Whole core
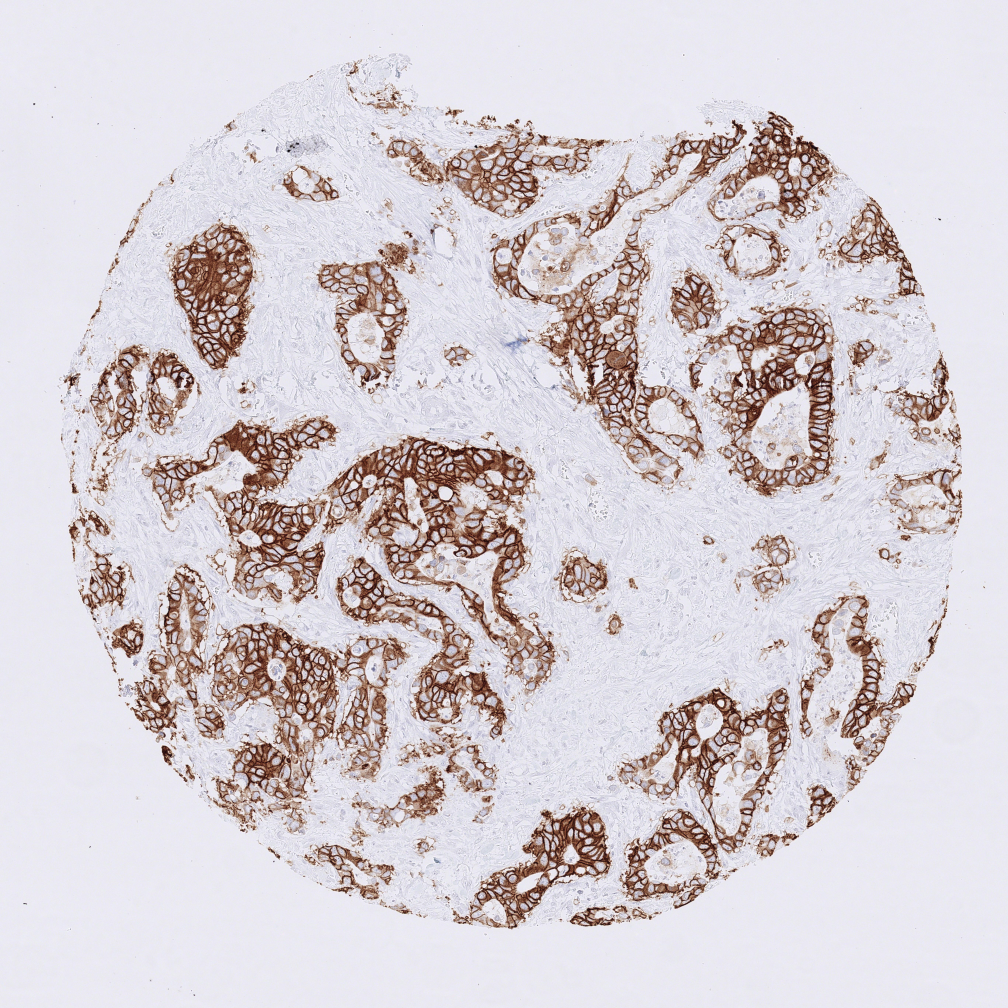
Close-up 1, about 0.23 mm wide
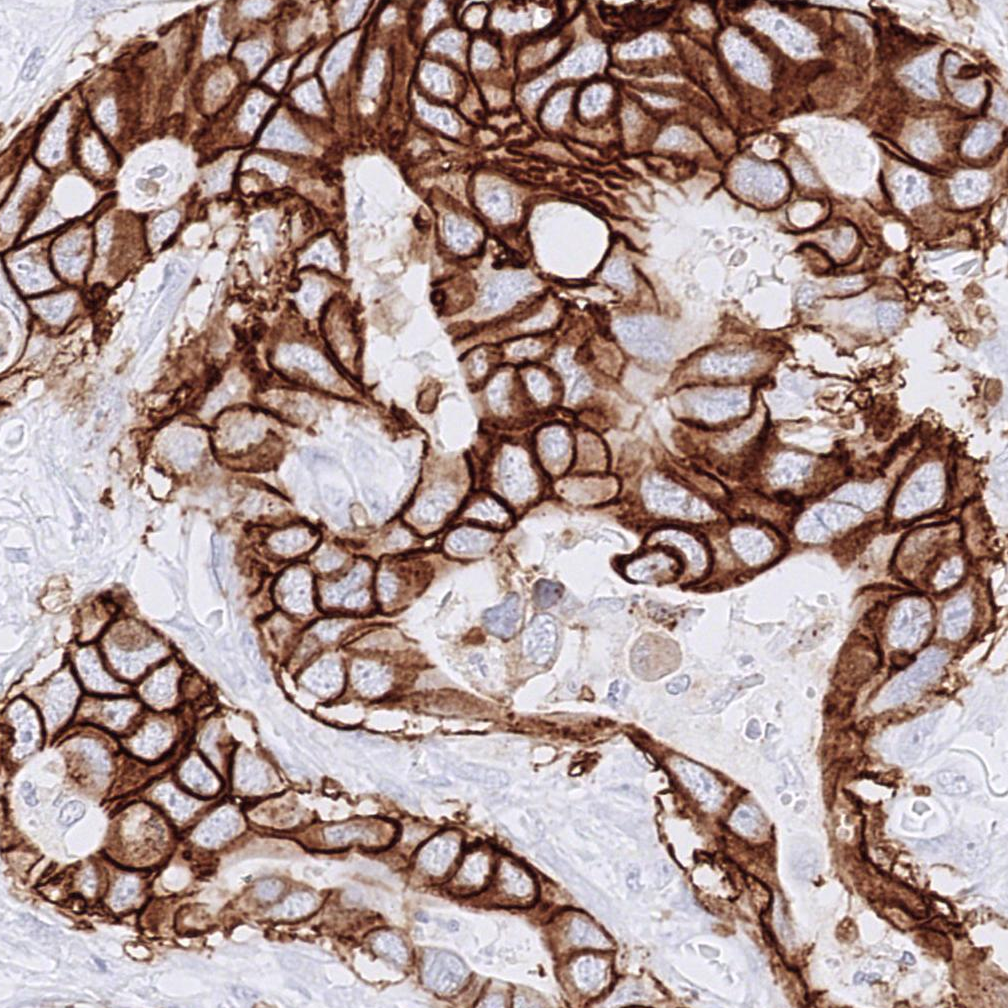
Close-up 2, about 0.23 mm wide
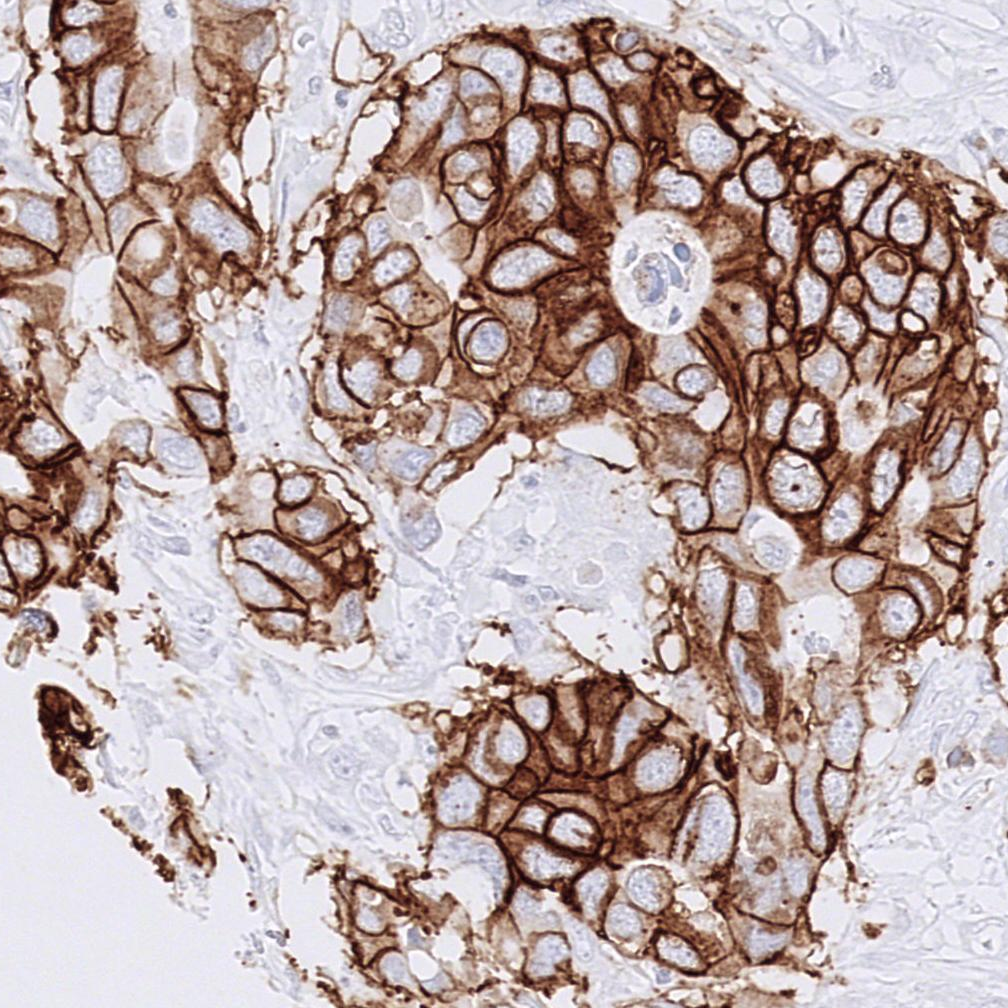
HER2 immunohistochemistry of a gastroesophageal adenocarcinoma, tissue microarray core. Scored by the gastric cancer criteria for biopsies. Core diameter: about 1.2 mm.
IHC score: 3+, positive. This score means strong complete, basolateral or lateral membrane staining in a group of at least 5 tumor cells.